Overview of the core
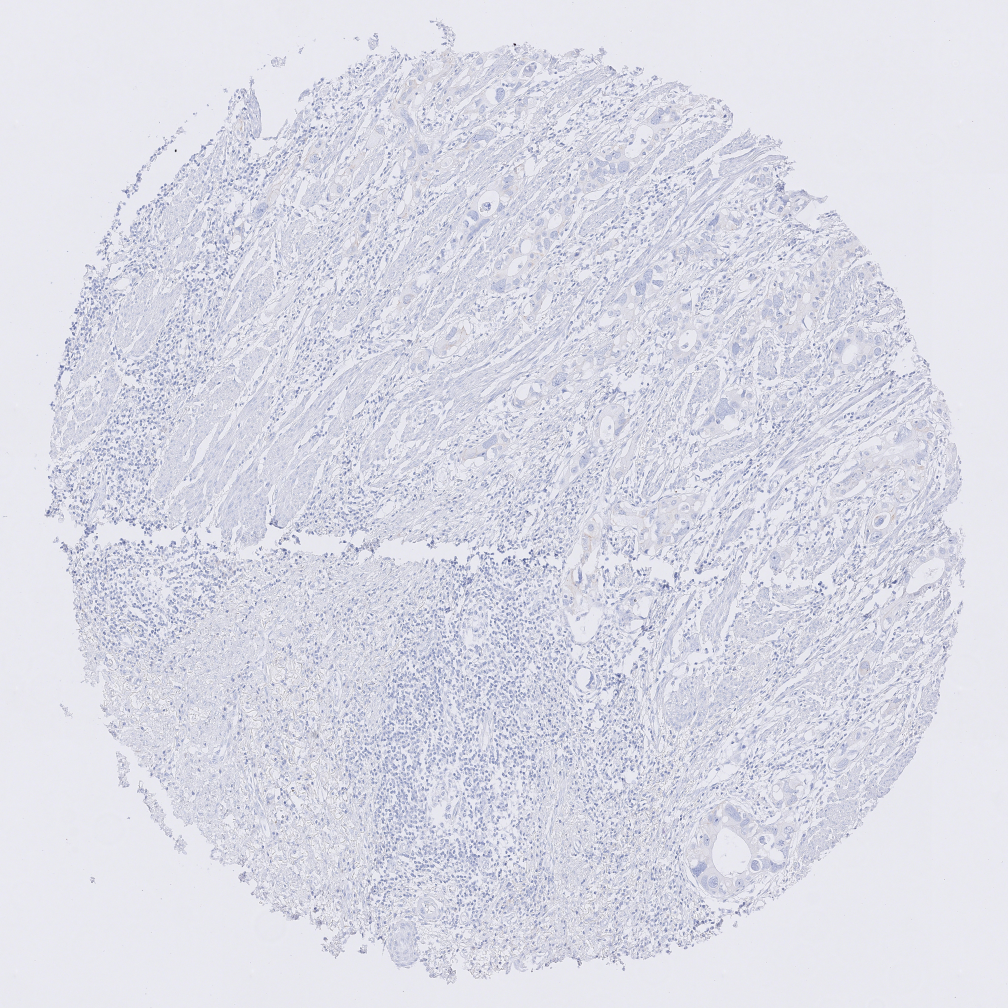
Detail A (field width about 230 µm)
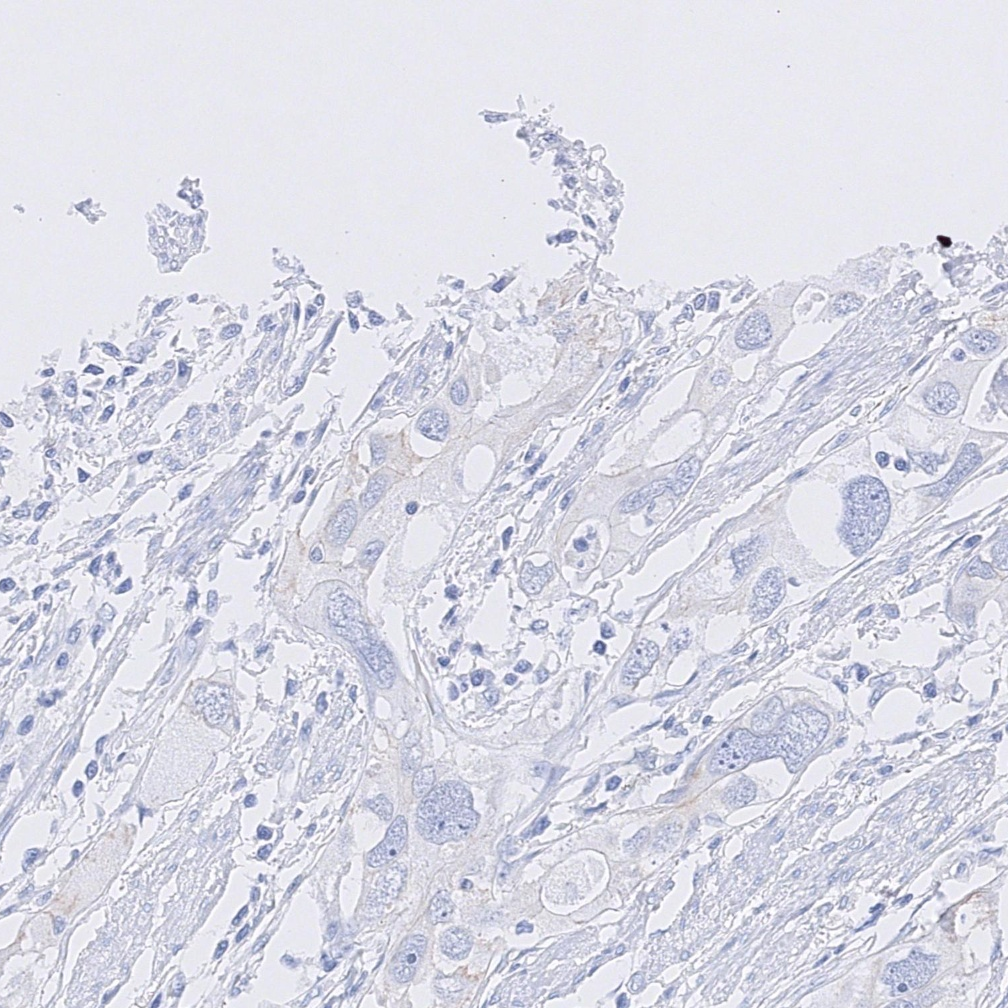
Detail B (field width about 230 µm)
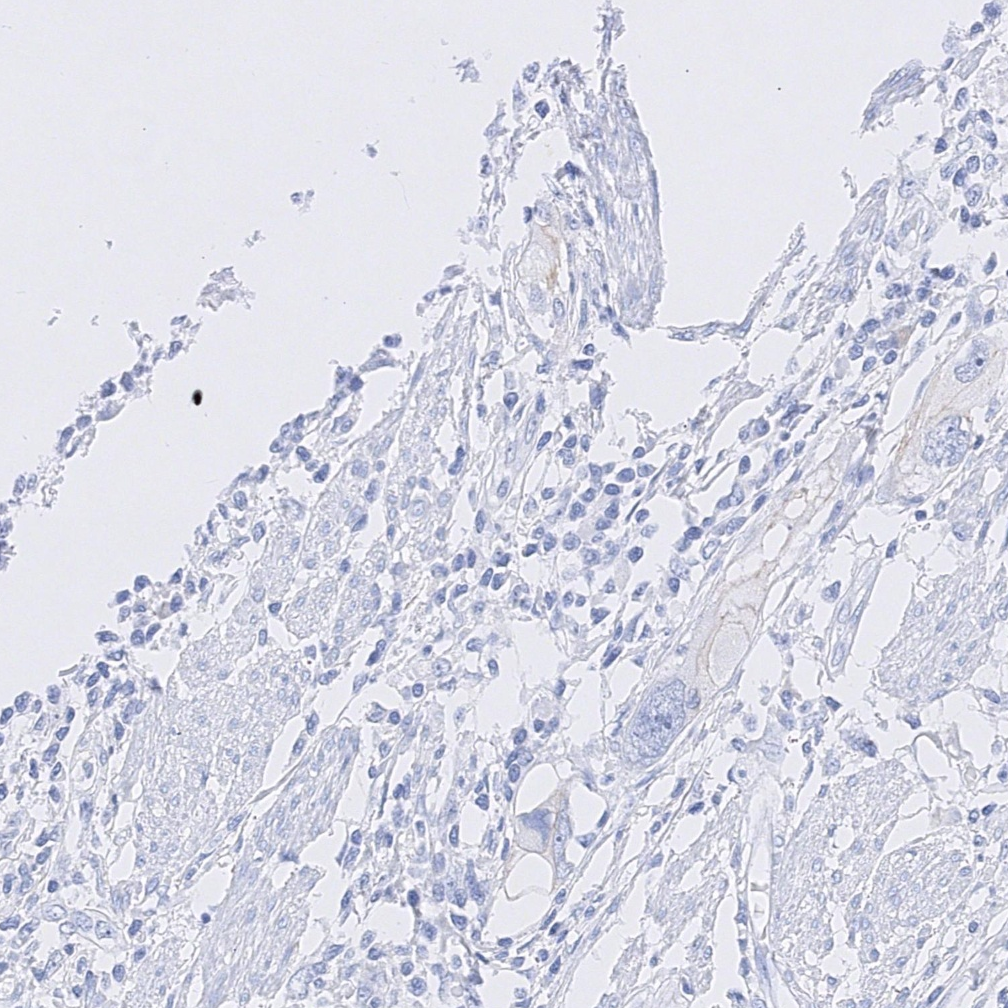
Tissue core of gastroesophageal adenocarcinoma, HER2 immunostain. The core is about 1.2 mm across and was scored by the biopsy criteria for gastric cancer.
HER2 status: negative